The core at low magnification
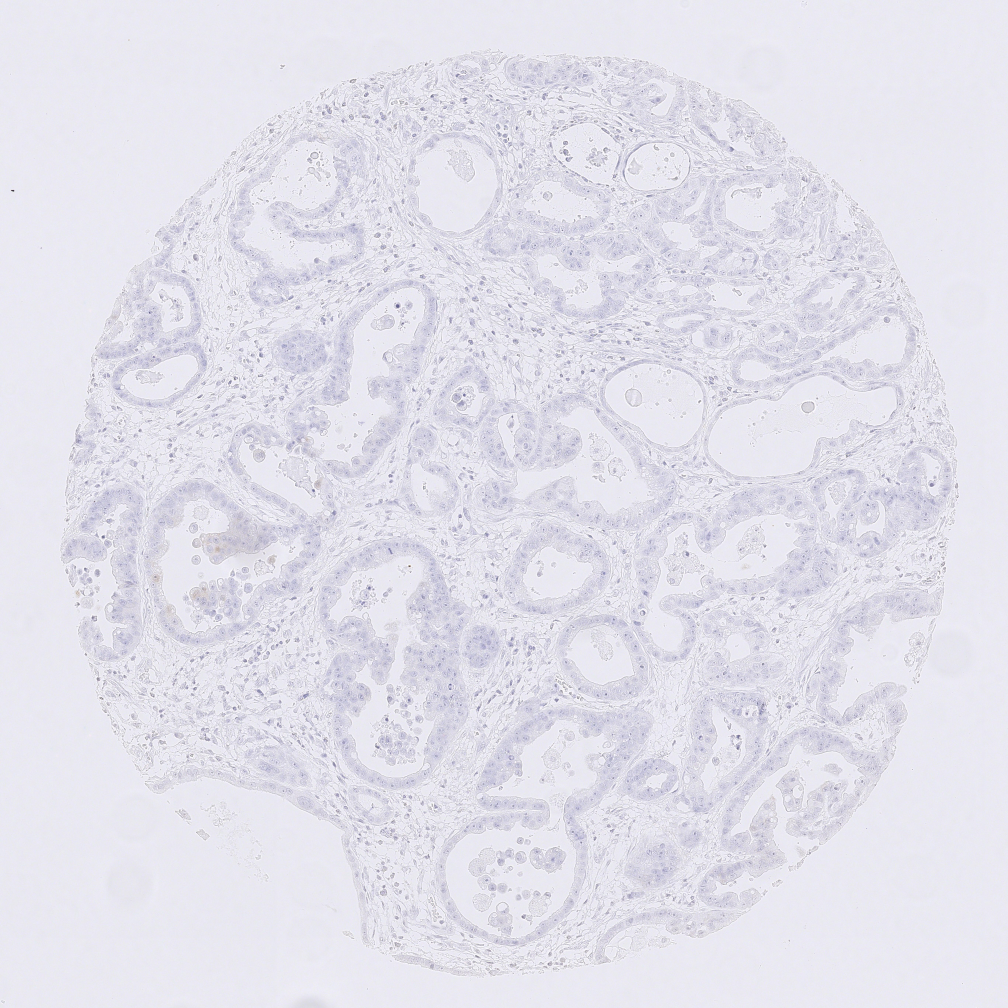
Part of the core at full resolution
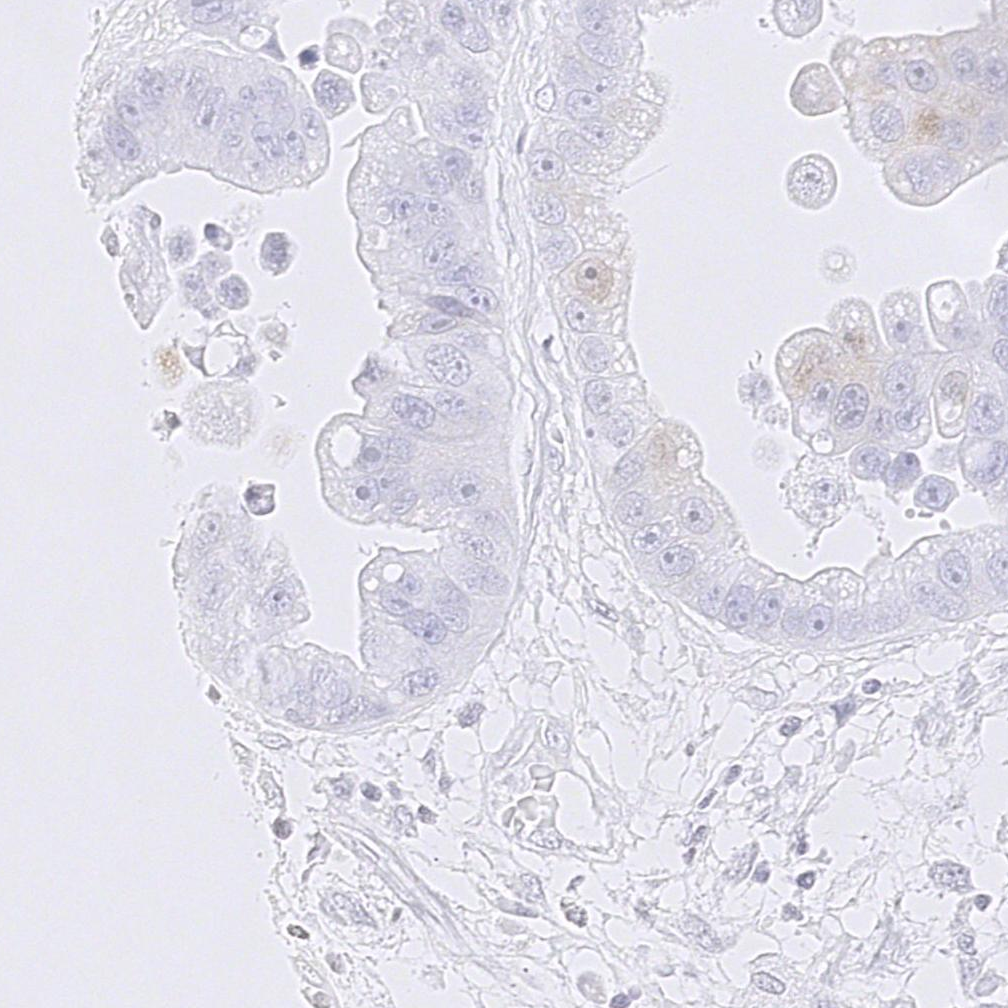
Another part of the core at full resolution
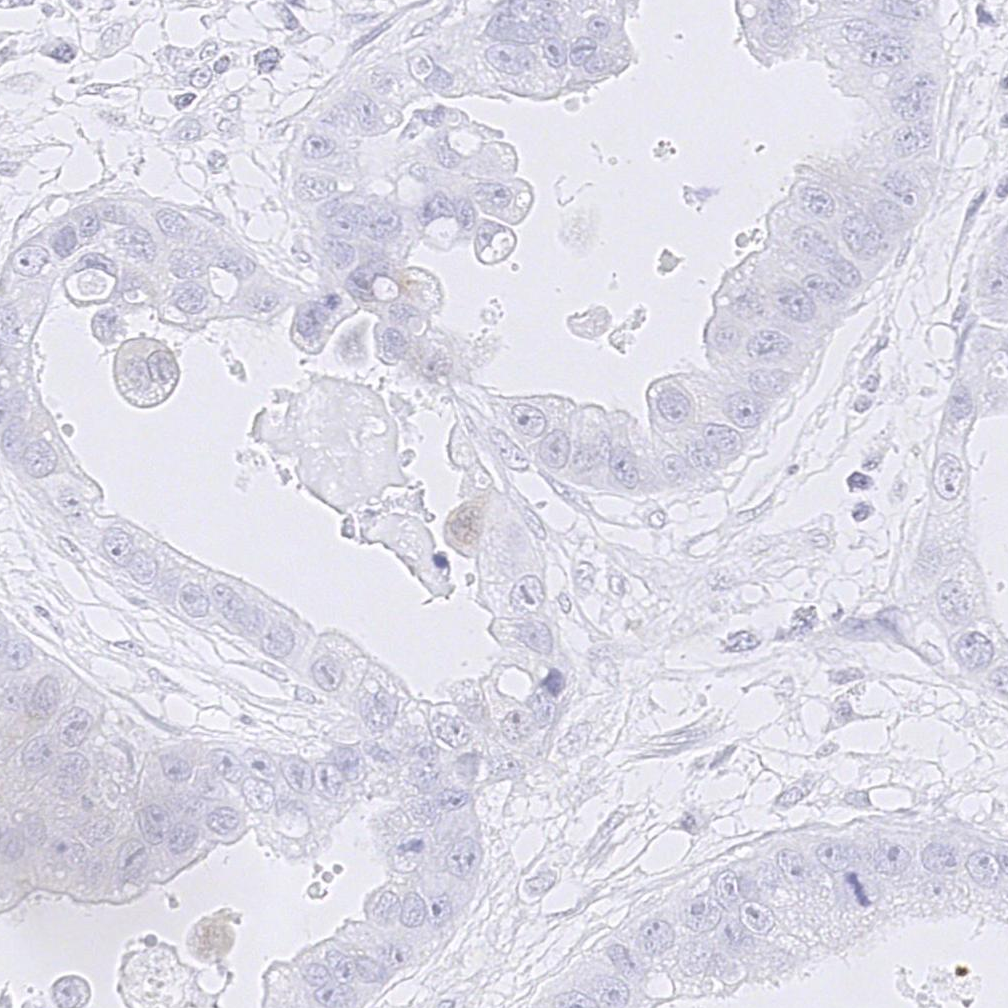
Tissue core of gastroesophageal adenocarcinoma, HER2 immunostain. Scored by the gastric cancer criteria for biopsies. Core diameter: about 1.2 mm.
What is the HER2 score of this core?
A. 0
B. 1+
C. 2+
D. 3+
A. 0